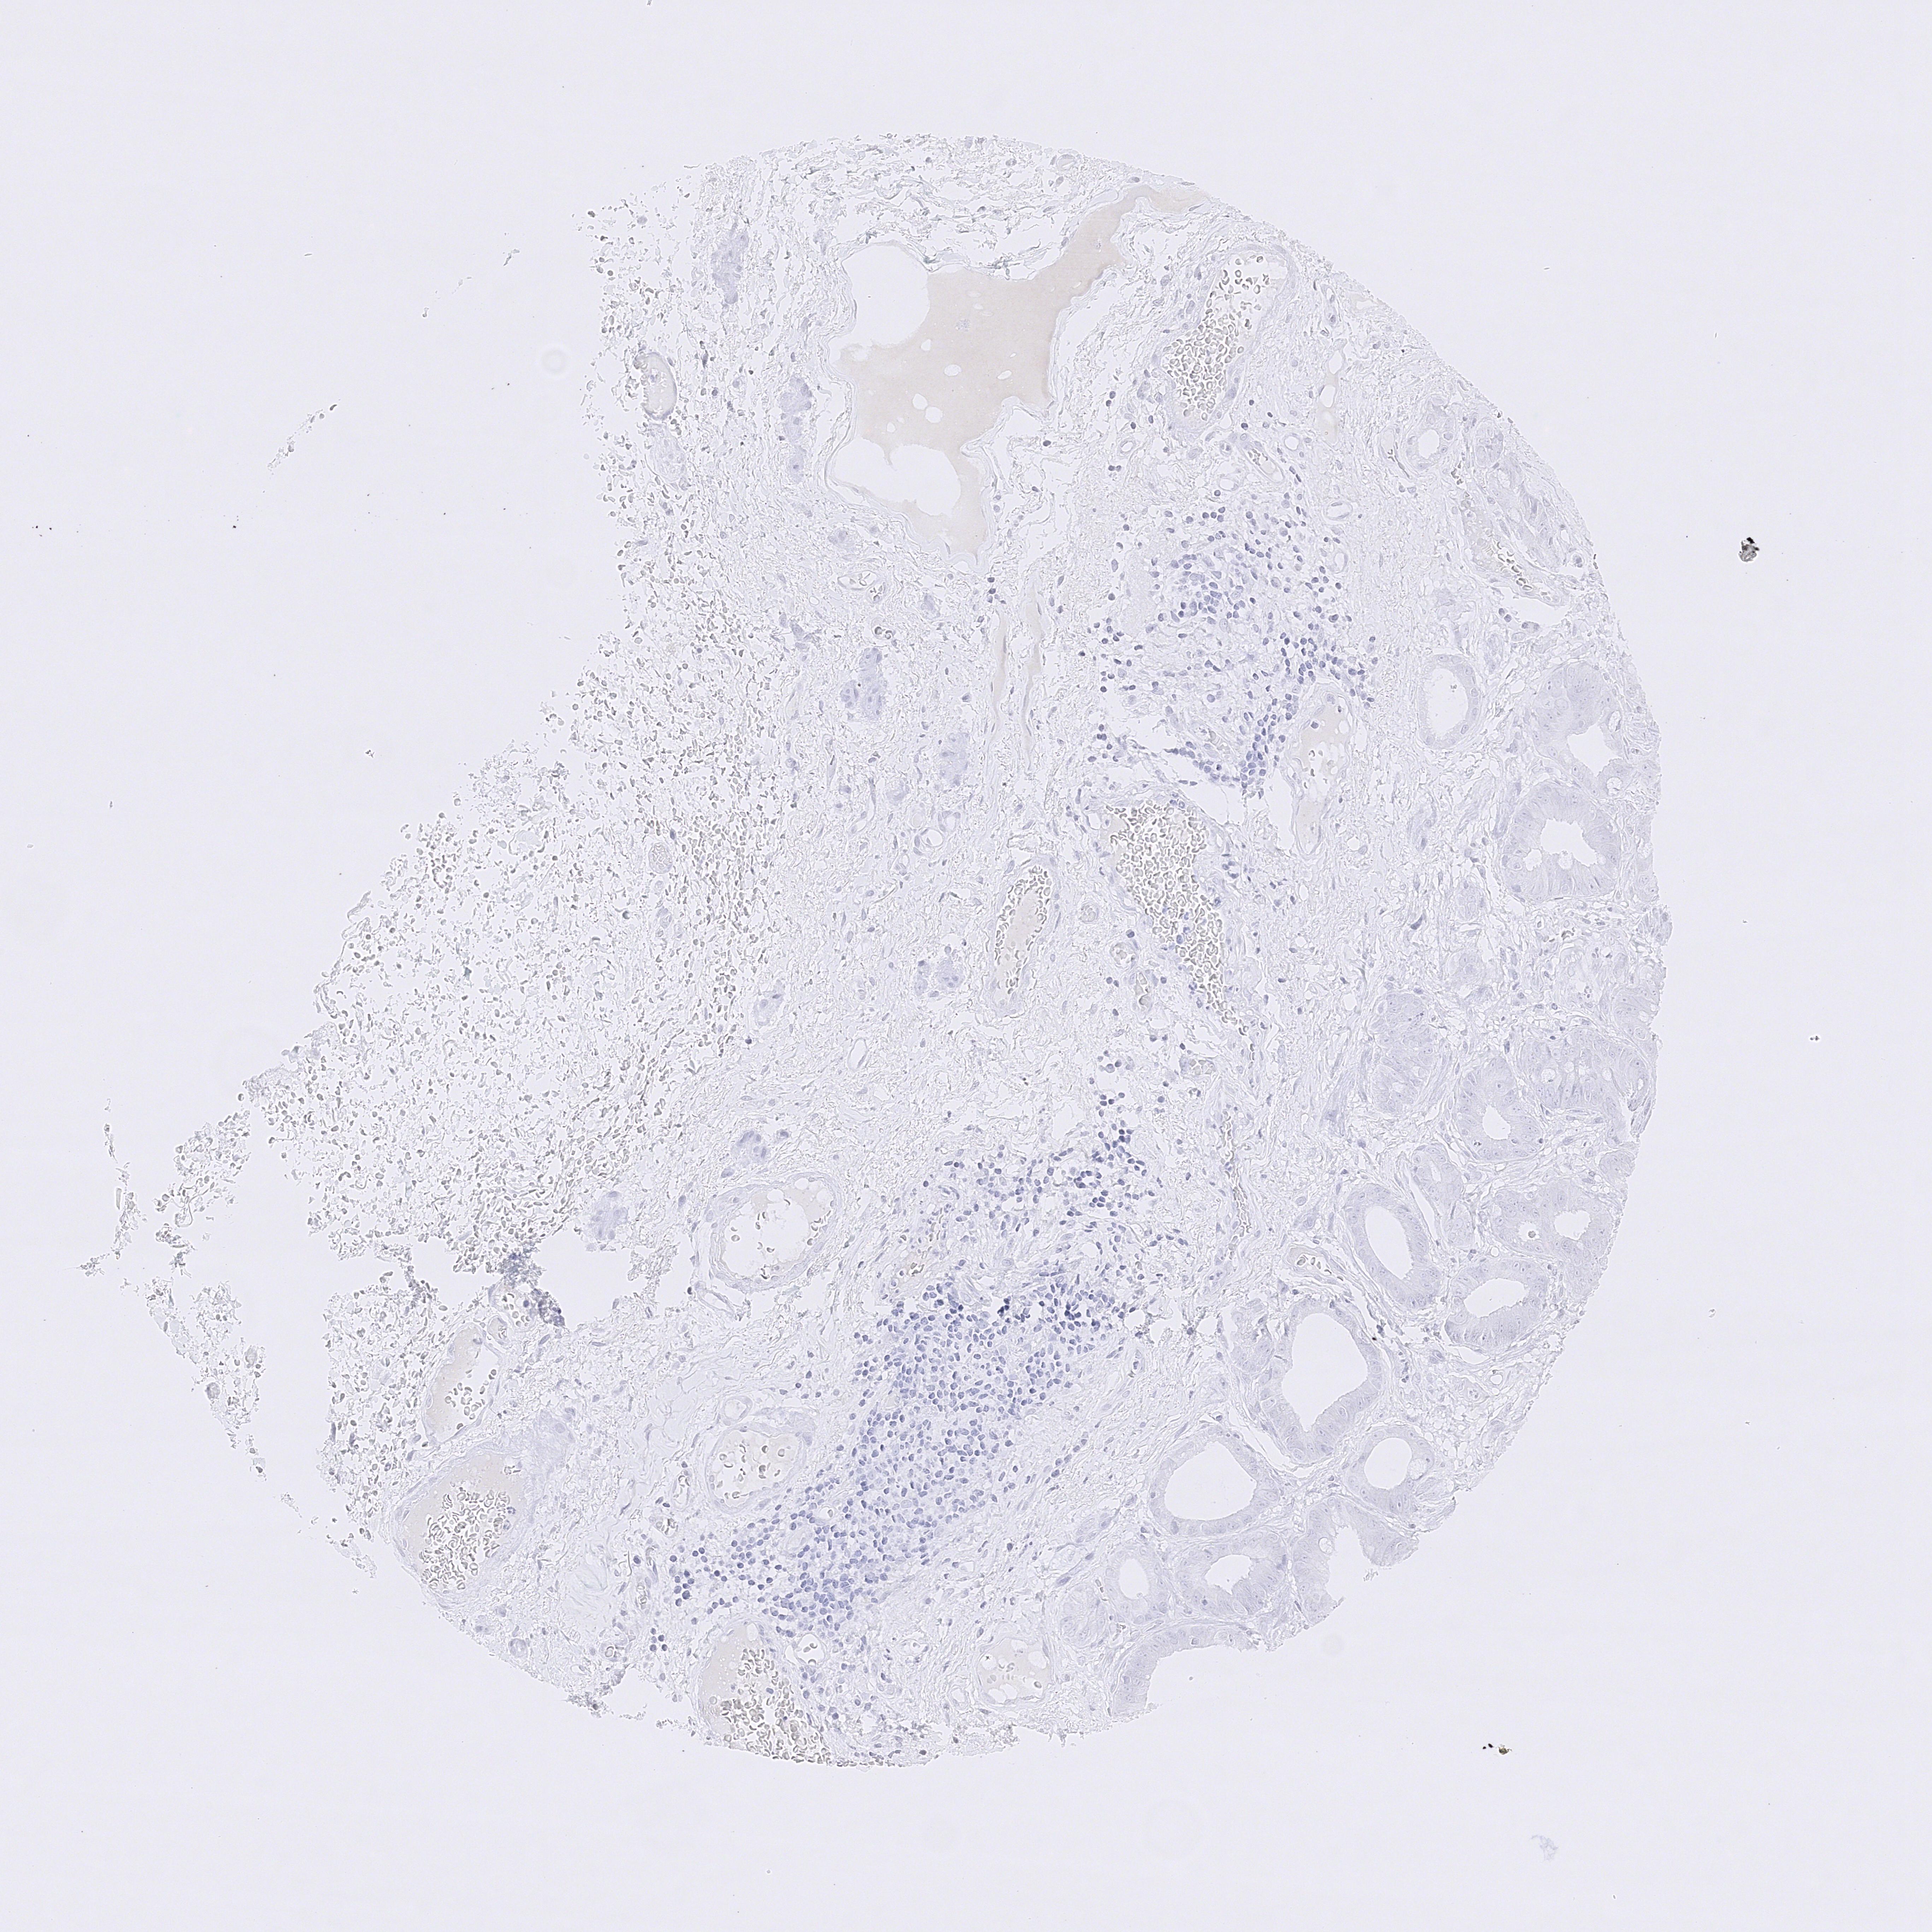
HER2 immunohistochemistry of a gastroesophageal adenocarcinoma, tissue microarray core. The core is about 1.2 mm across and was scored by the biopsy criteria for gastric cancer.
IHC score 0, negative.